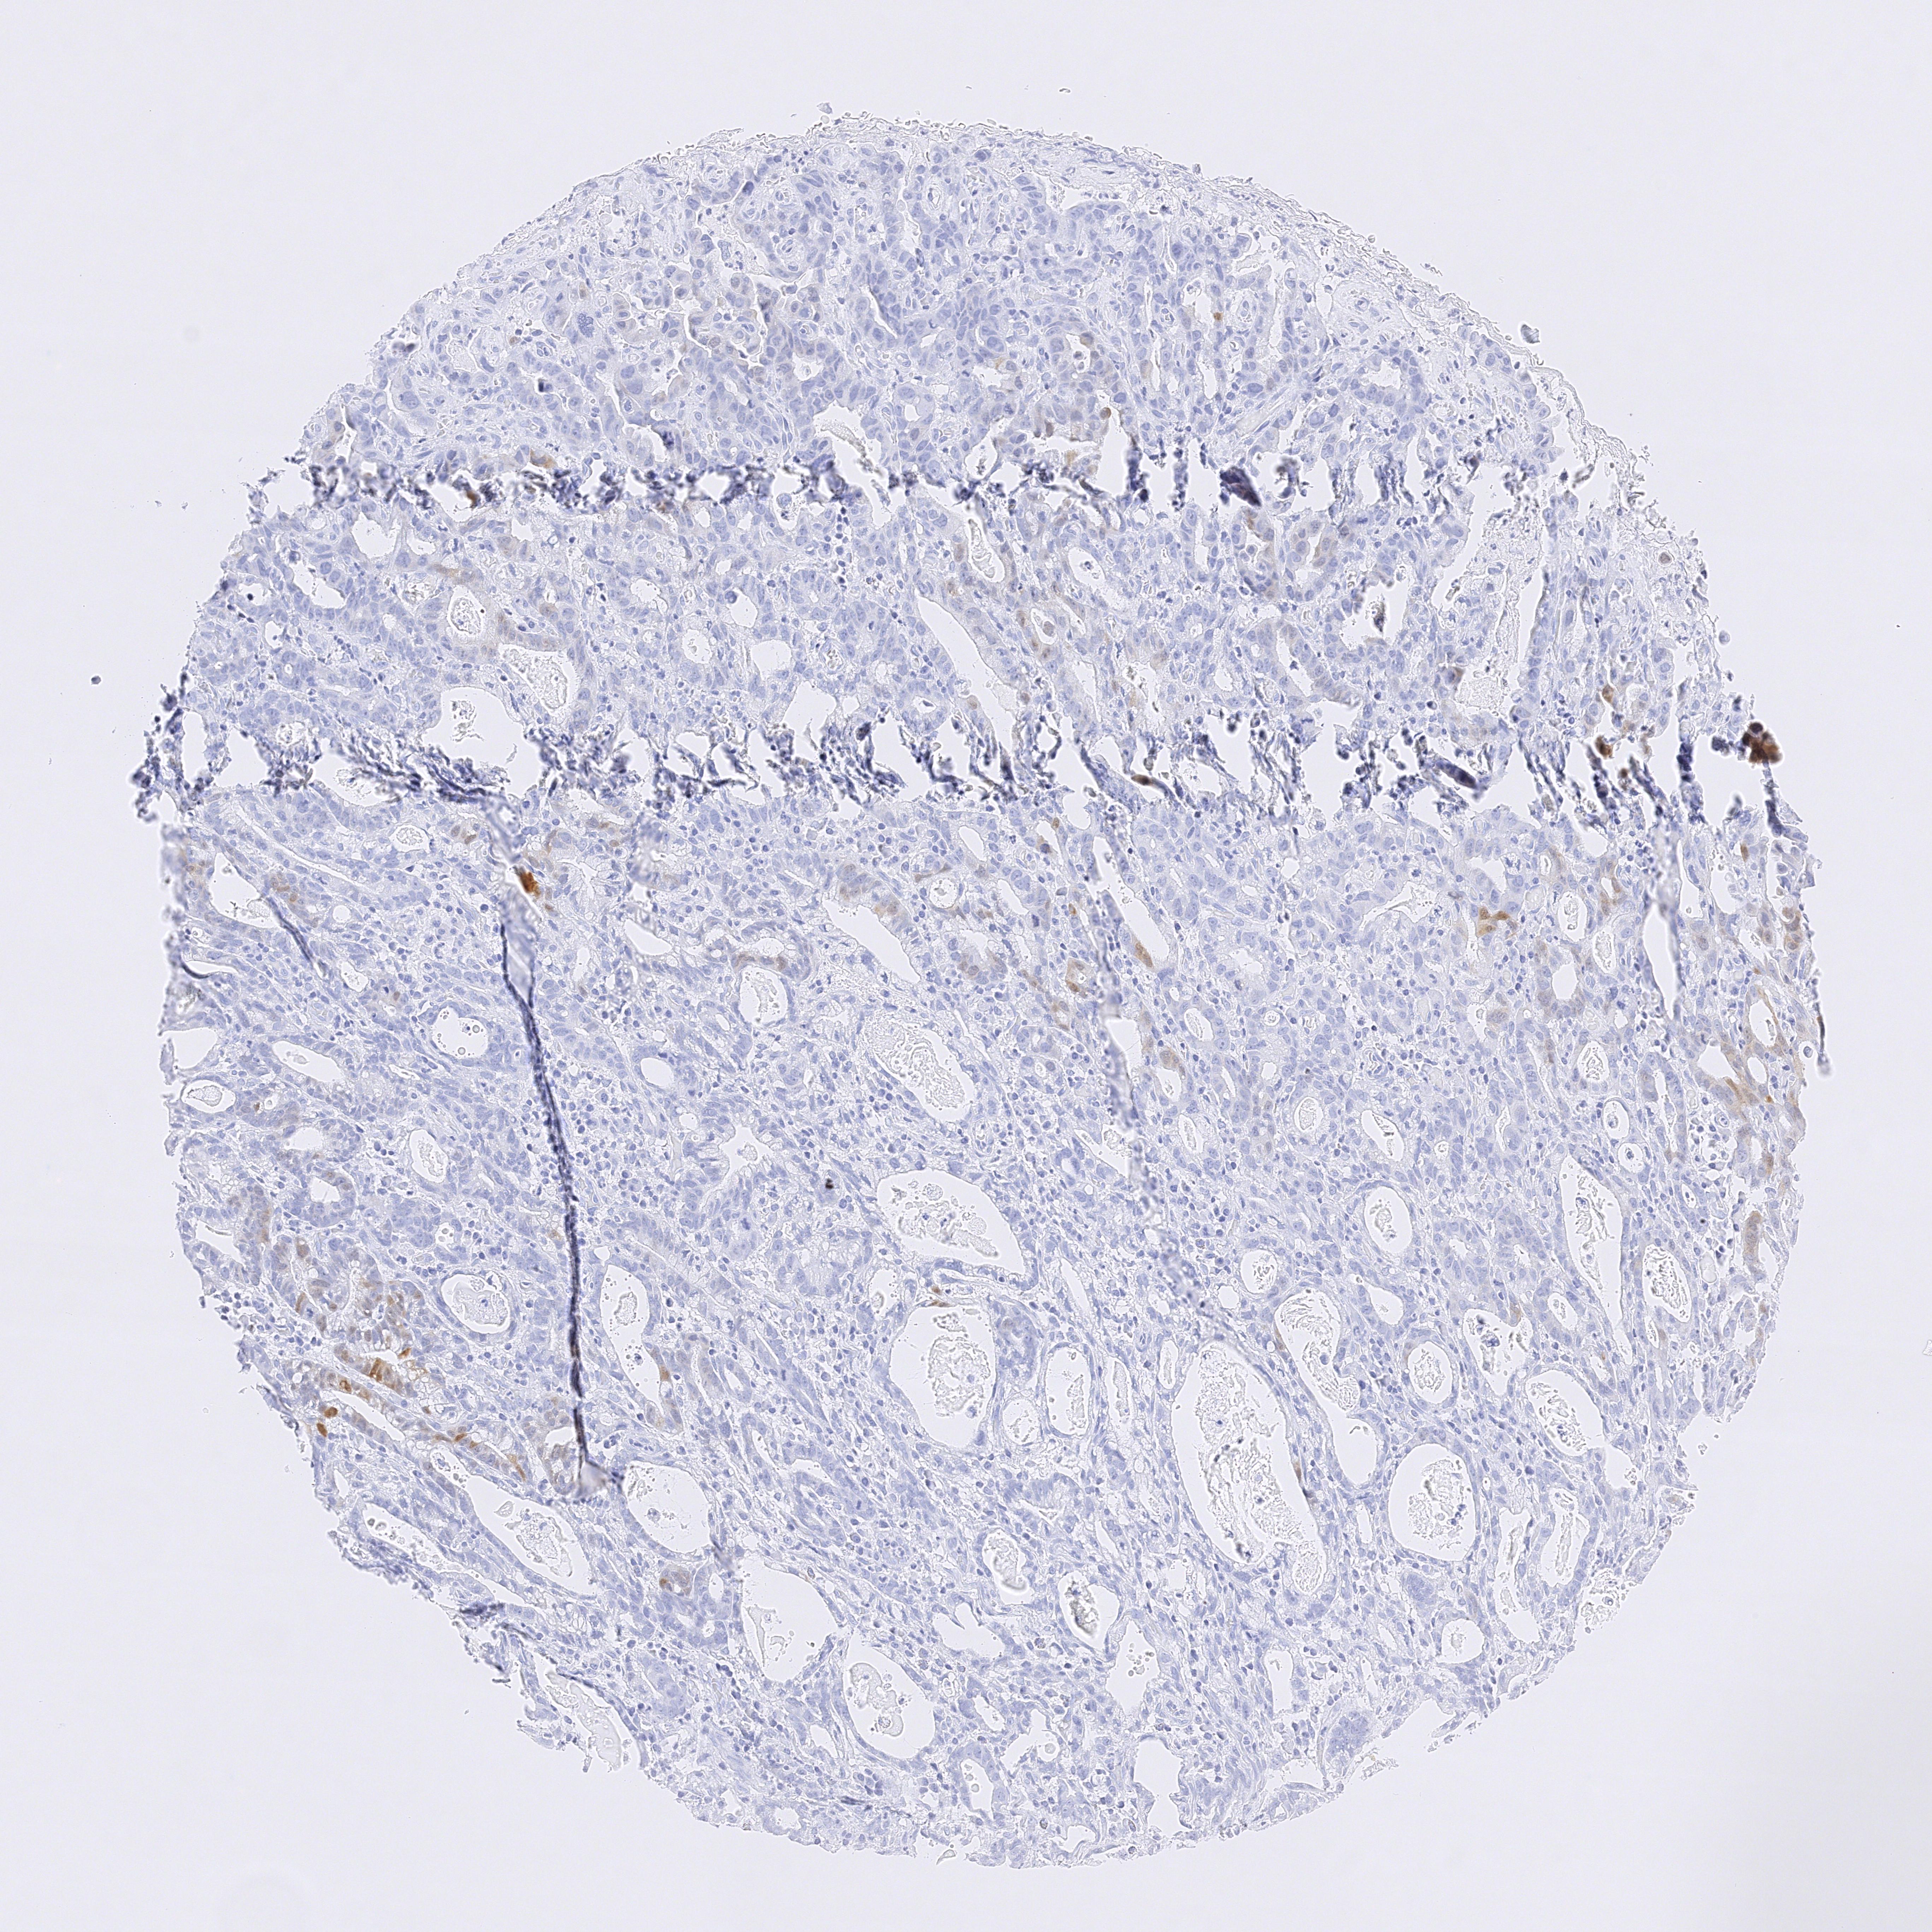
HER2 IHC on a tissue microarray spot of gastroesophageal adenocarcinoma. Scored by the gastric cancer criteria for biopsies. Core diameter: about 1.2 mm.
{"her2_ihc_score": "1+", "interpretation": "negative"}